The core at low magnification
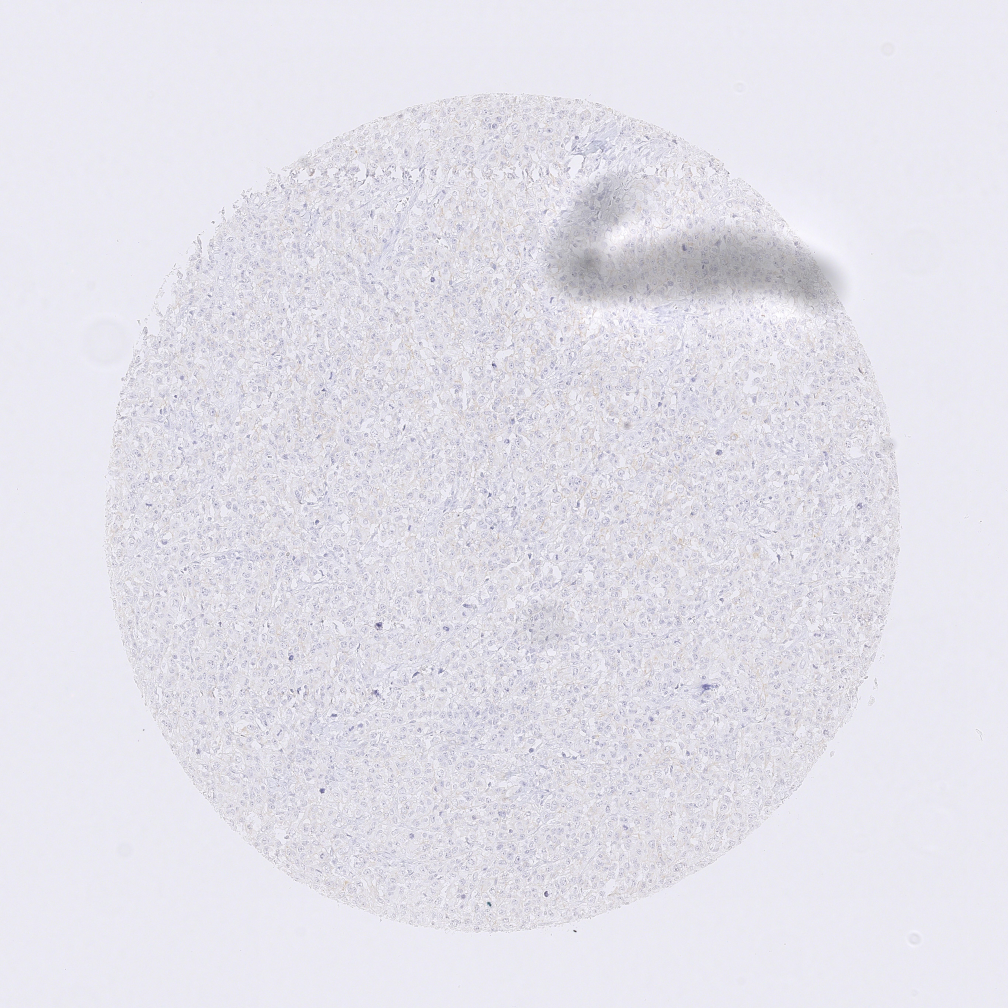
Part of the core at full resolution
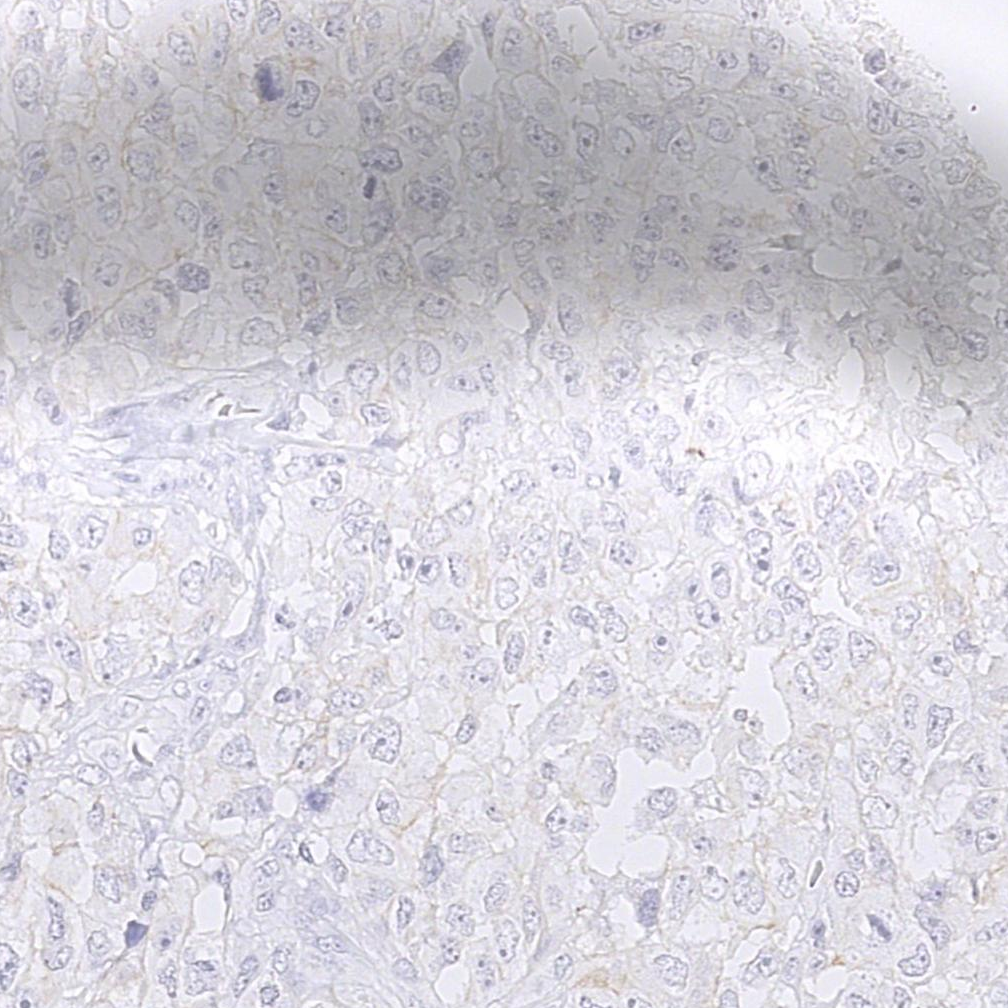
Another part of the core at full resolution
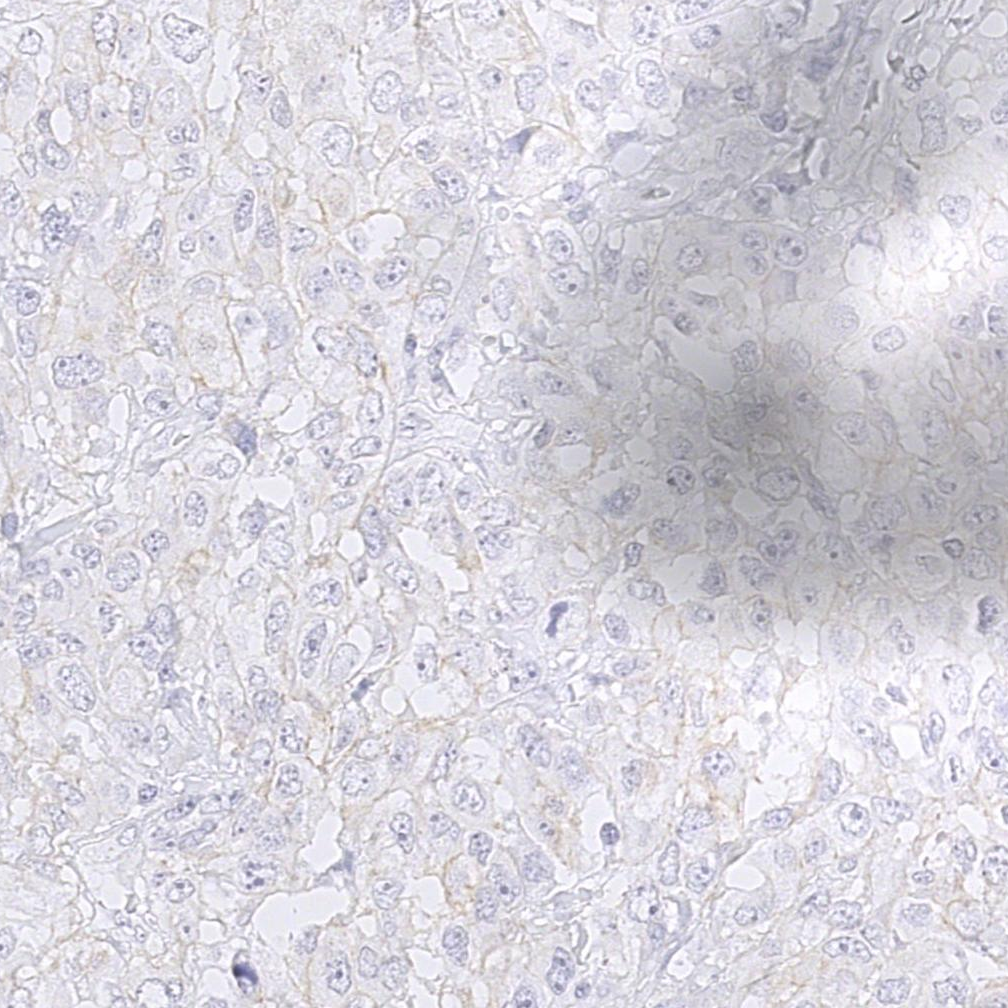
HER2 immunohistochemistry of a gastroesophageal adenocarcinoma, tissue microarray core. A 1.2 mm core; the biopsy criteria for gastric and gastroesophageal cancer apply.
{"her2_score": "0", "interpretation": "negative"}